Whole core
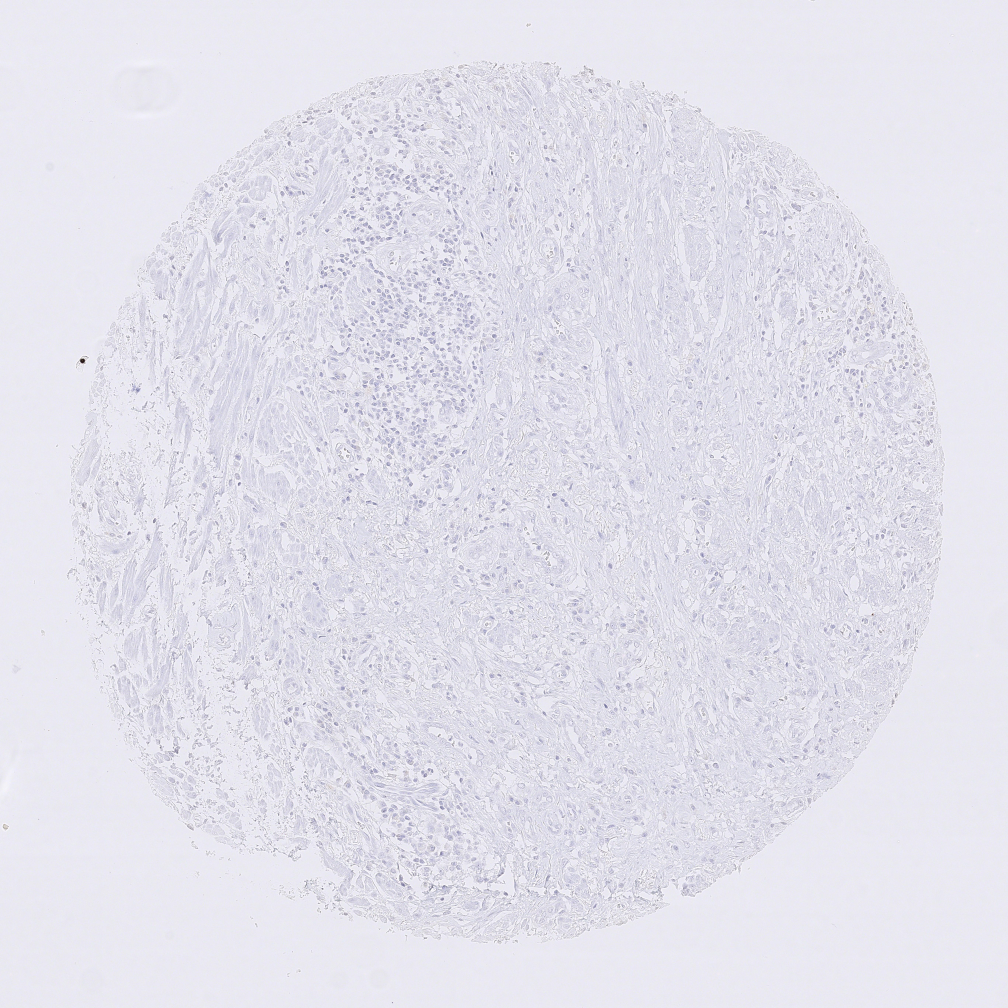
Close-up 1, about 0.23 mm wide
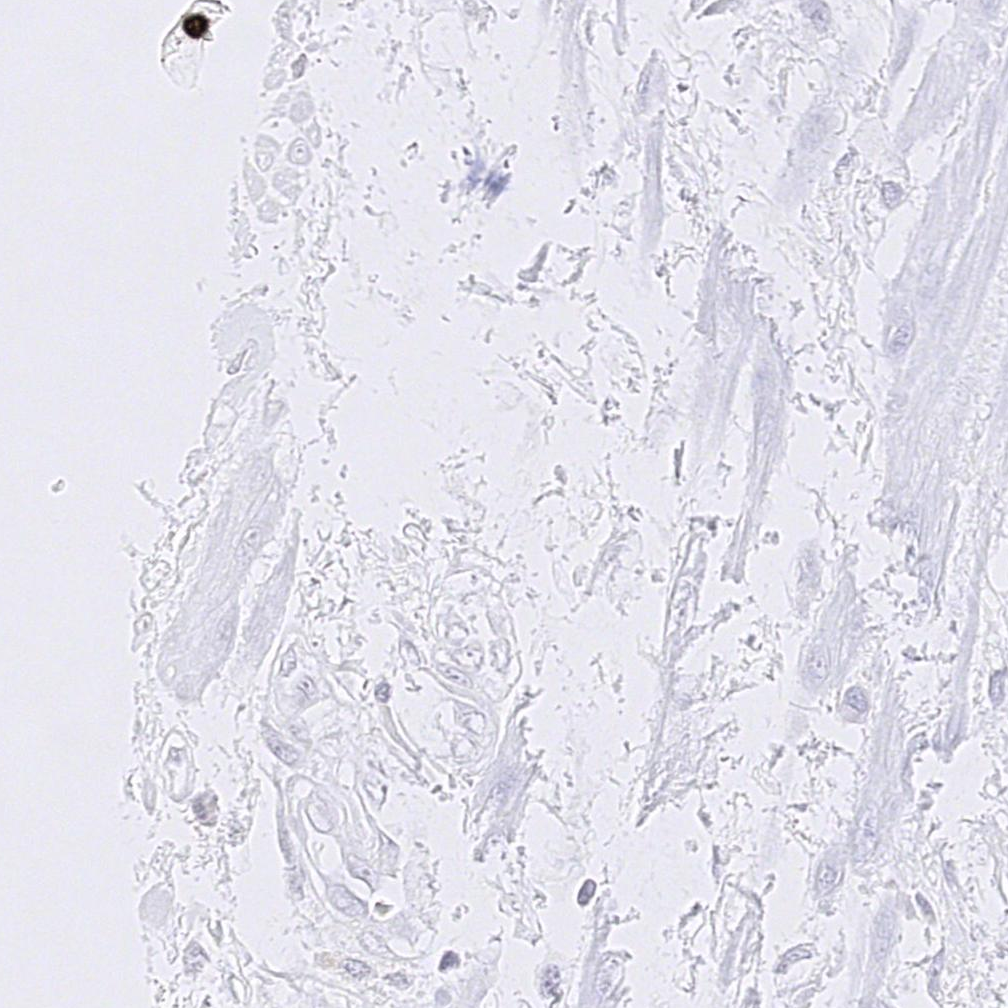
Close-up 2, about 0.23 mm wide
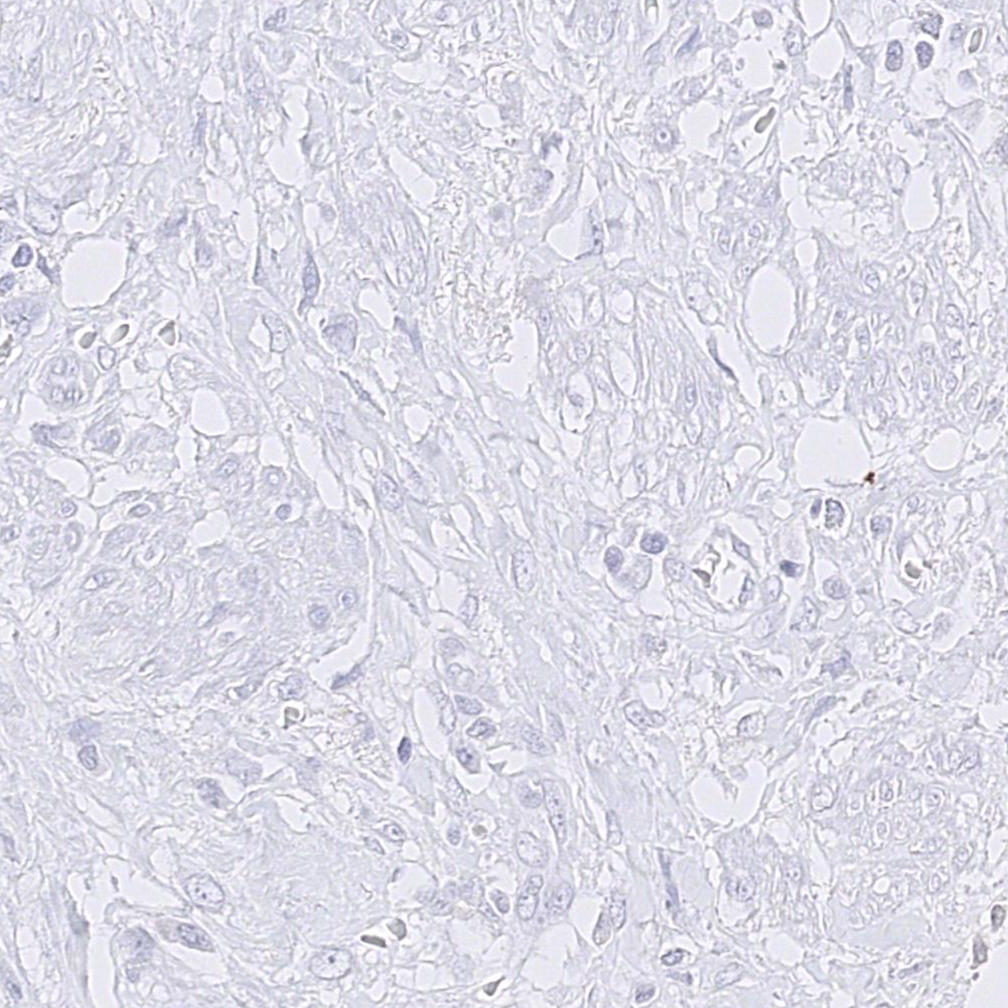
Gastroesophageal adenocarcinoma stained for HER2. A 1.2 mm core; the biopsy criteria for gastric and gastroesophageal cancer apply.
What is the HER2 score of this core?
Score 0, which is negative.